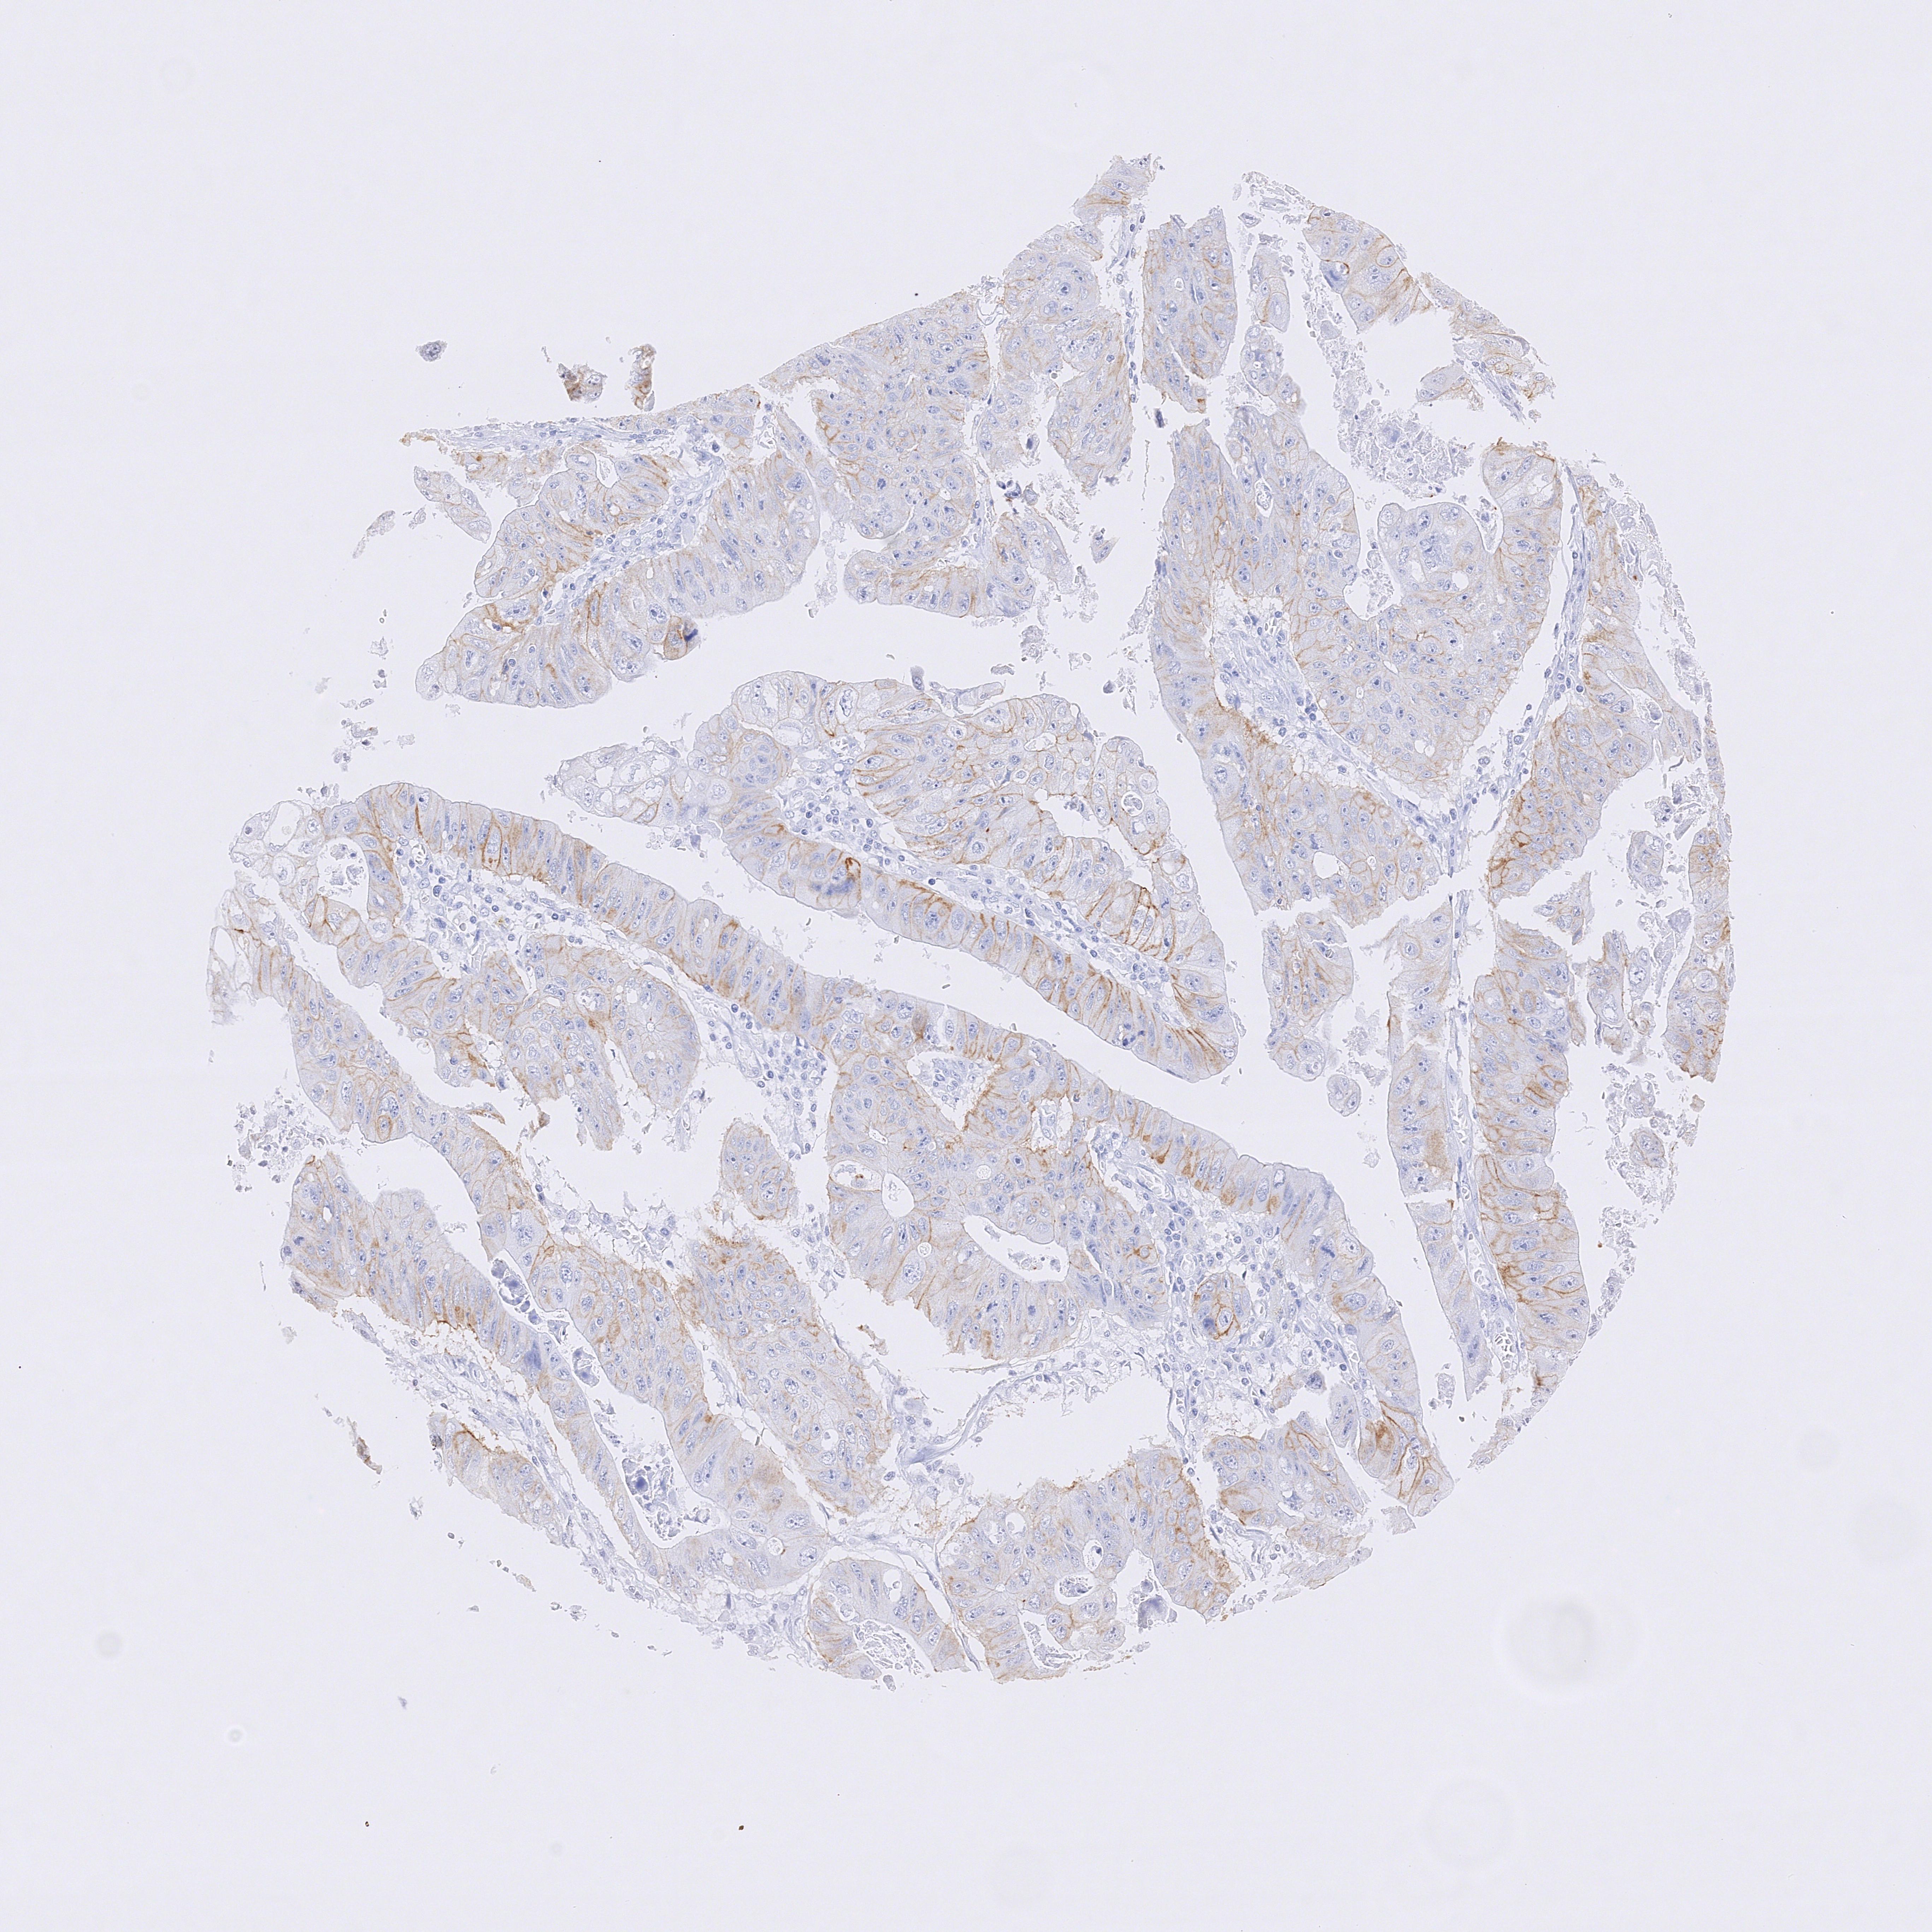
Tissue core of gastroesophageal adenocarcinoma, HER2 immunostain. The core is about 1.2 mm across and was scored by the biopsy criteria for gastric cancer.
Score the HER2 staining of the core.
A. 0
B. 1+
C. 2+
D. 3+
C. 2+
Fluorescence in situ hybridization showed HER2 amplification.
Final HER2 status: positive.